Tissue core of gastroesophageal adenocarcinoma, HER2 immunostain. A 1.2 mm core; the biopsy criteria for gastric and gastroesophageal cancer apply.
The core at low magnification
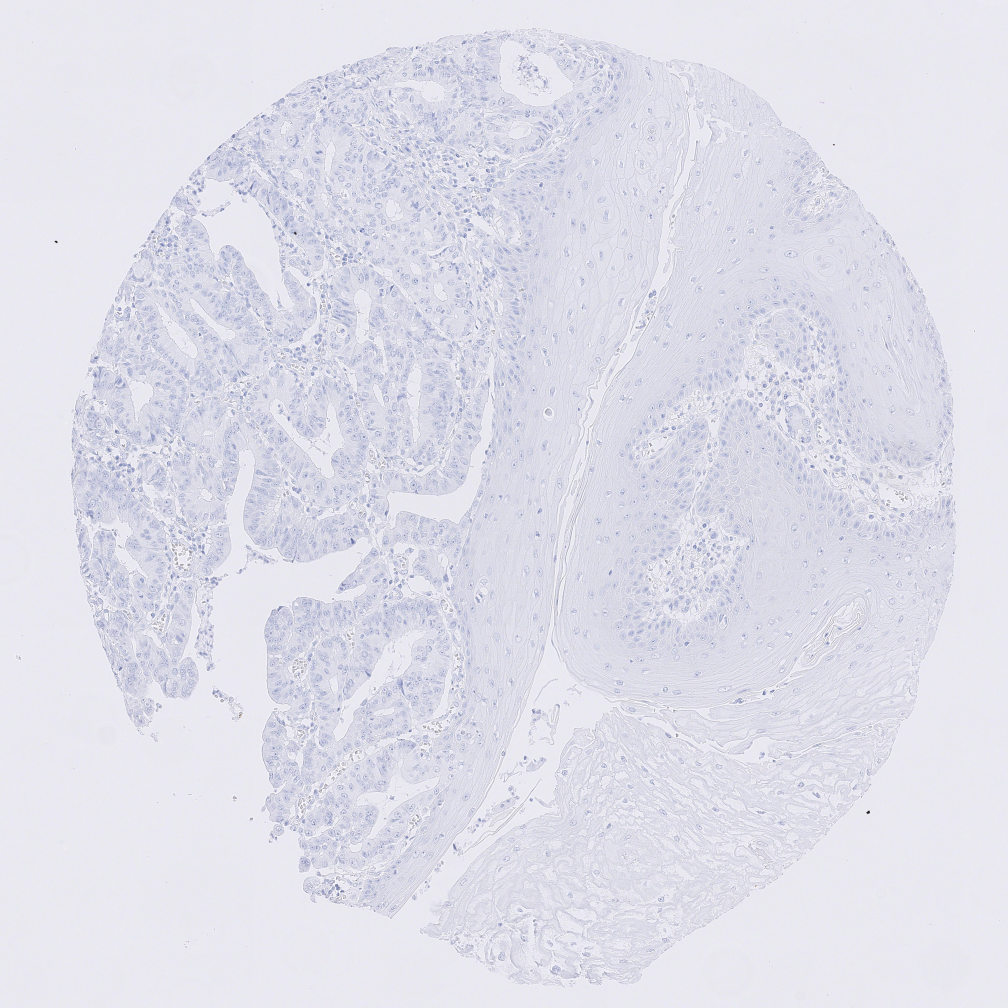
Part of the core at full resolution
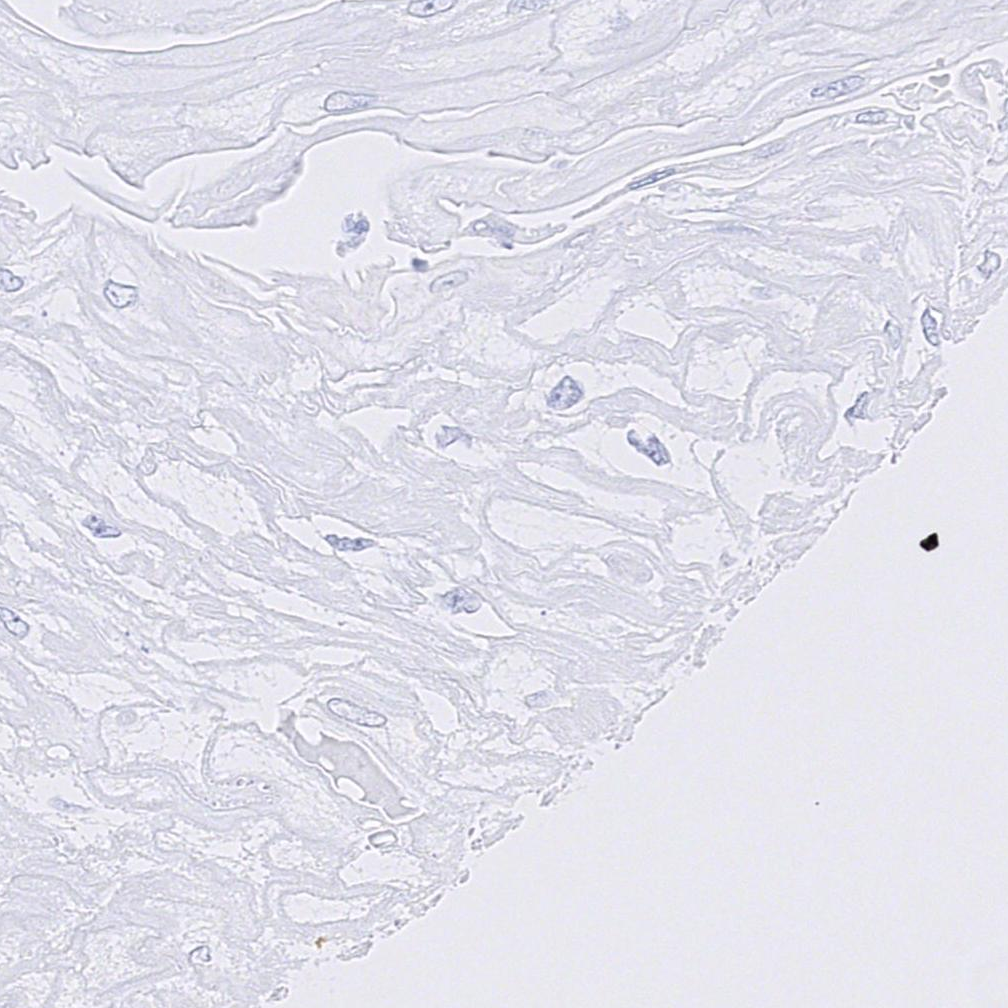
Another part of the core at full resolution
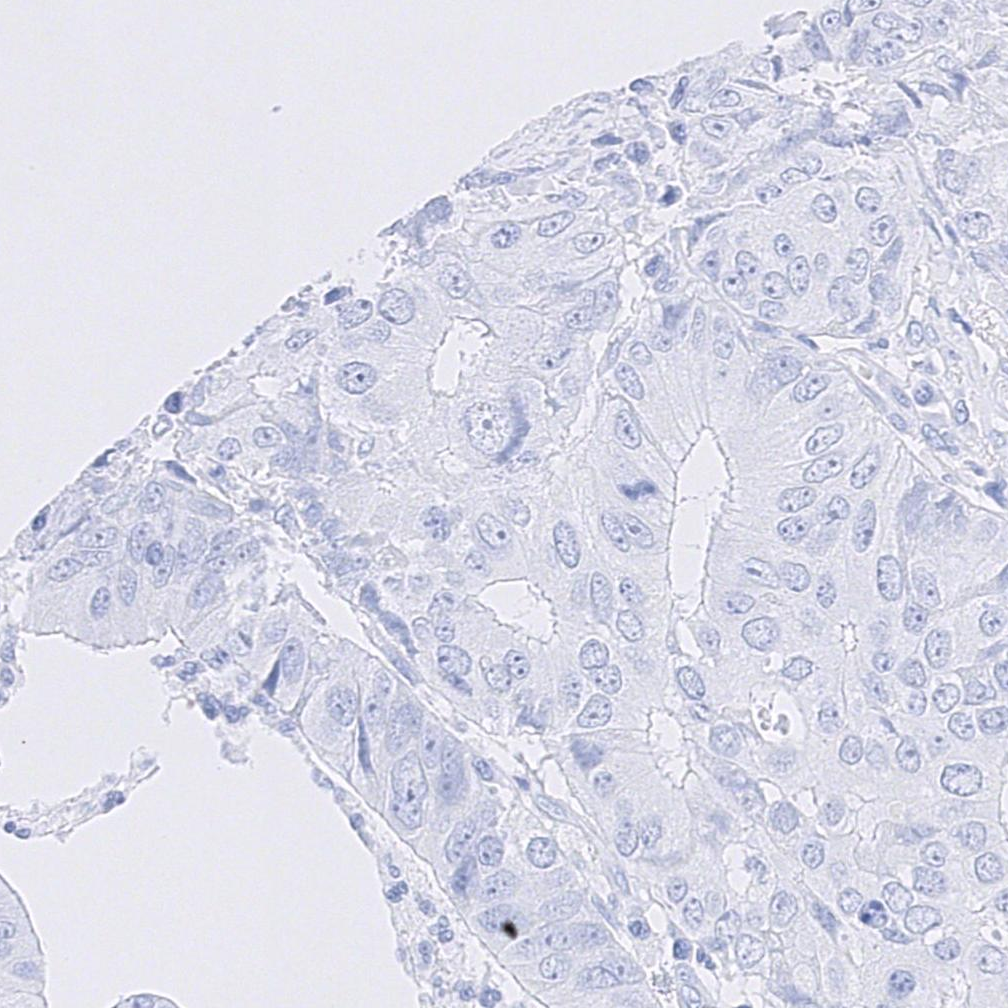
{"her2_score": "0", "interpretation": "negative"}